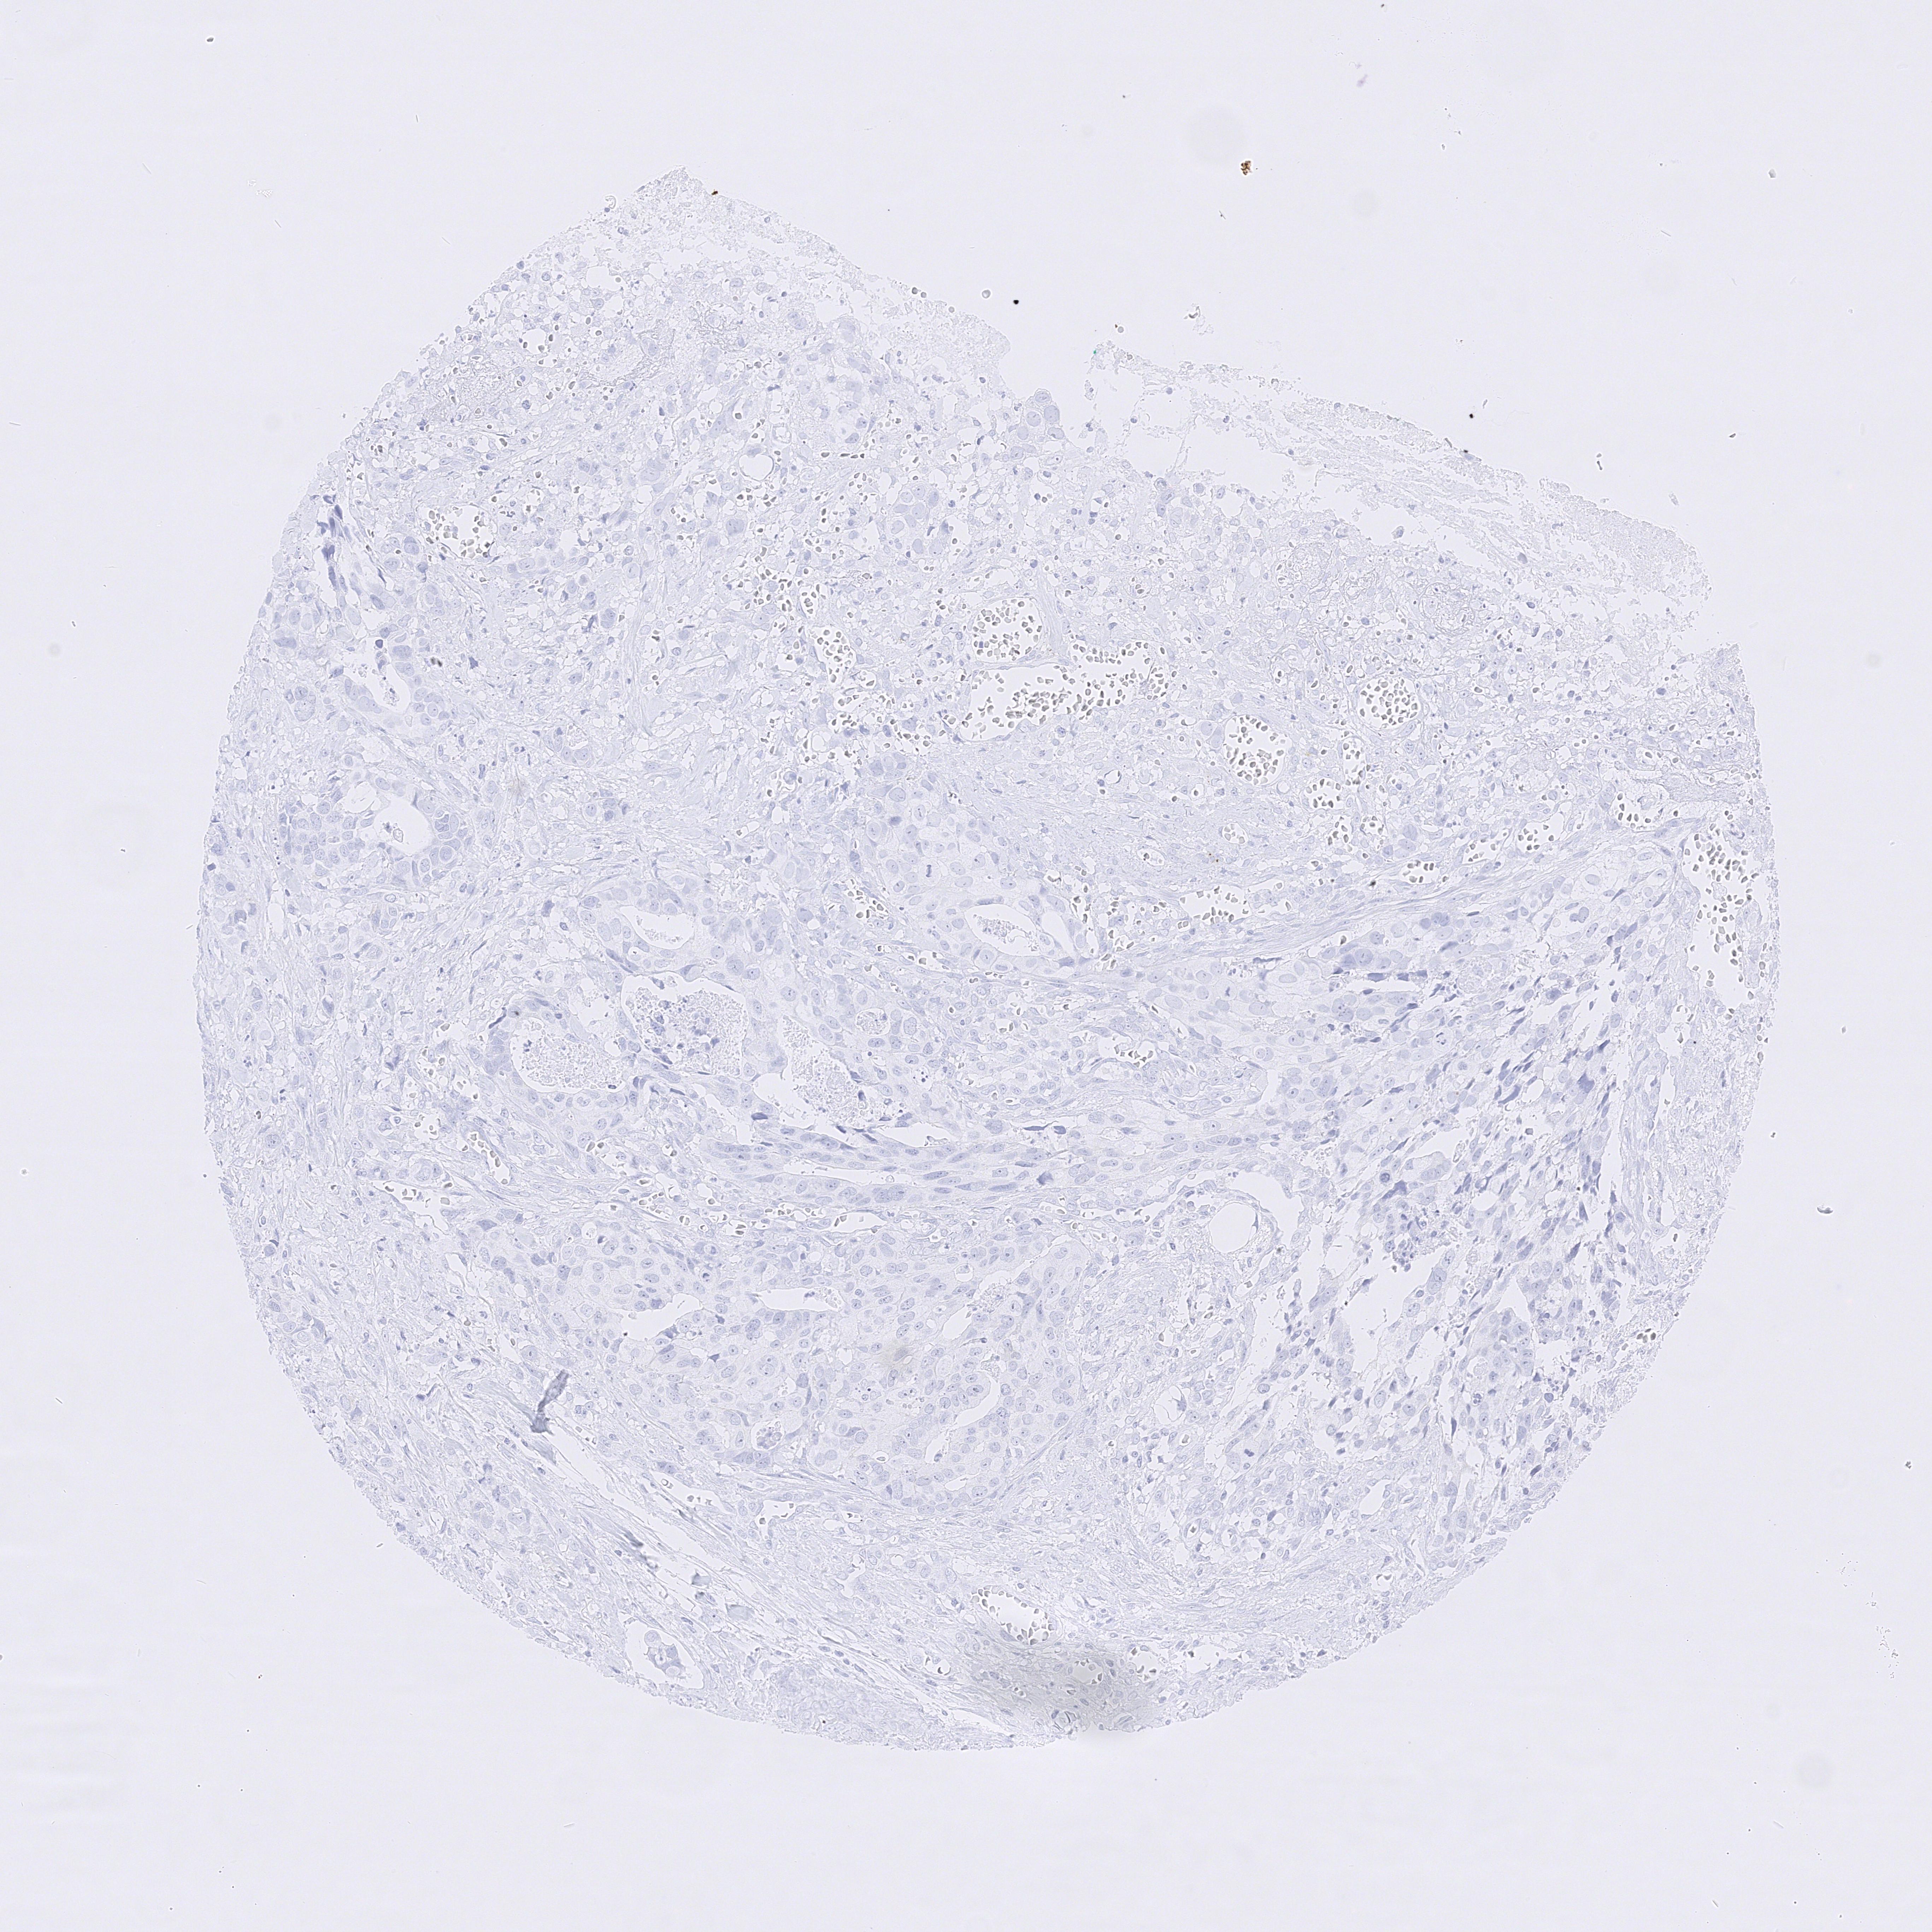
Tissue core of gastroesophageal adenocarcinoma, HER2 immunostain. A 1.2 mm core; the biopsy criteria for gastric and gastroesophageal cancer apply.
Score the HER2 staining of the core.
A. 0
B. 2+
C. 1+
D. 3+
A. 0